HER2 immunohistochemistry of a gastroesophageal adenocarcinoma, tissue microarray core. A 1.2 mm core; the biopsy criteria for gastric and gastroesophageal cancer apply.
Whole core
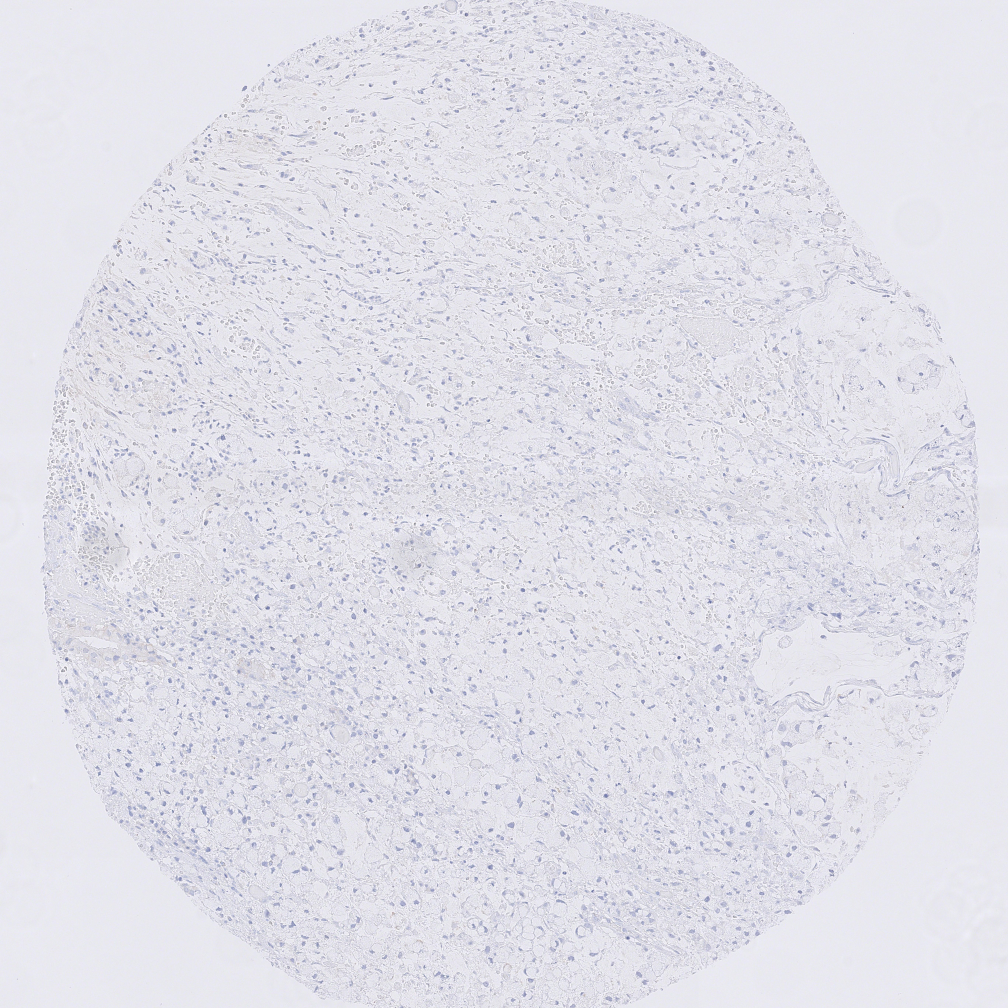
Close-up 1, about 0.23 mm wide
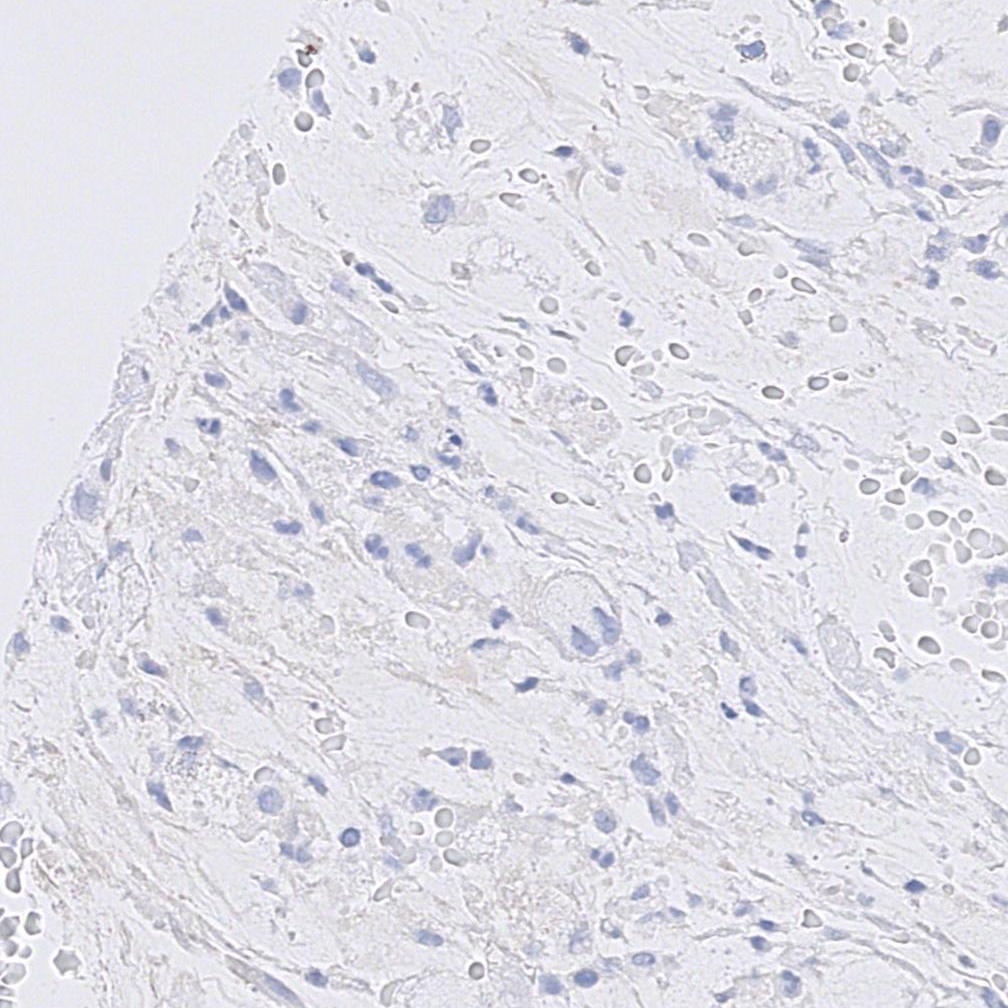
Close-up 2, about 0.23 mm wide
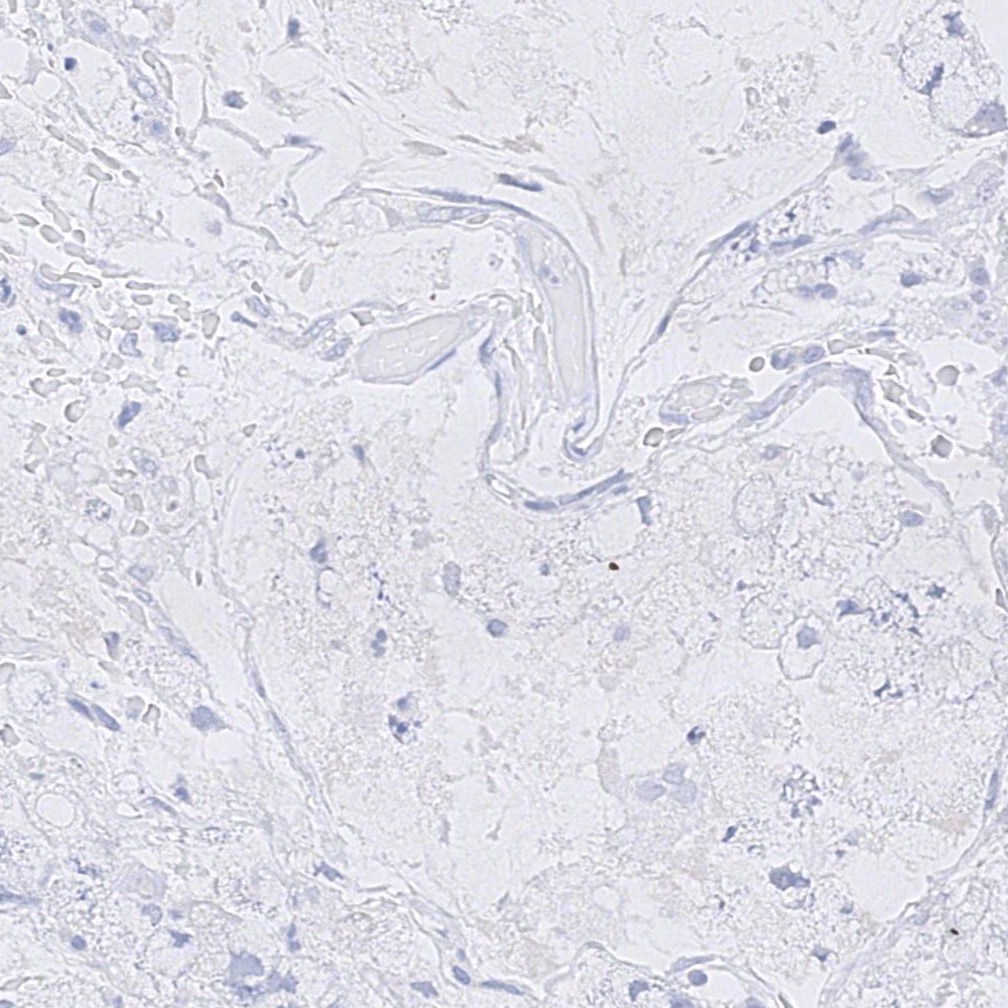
HER2 status: negative.